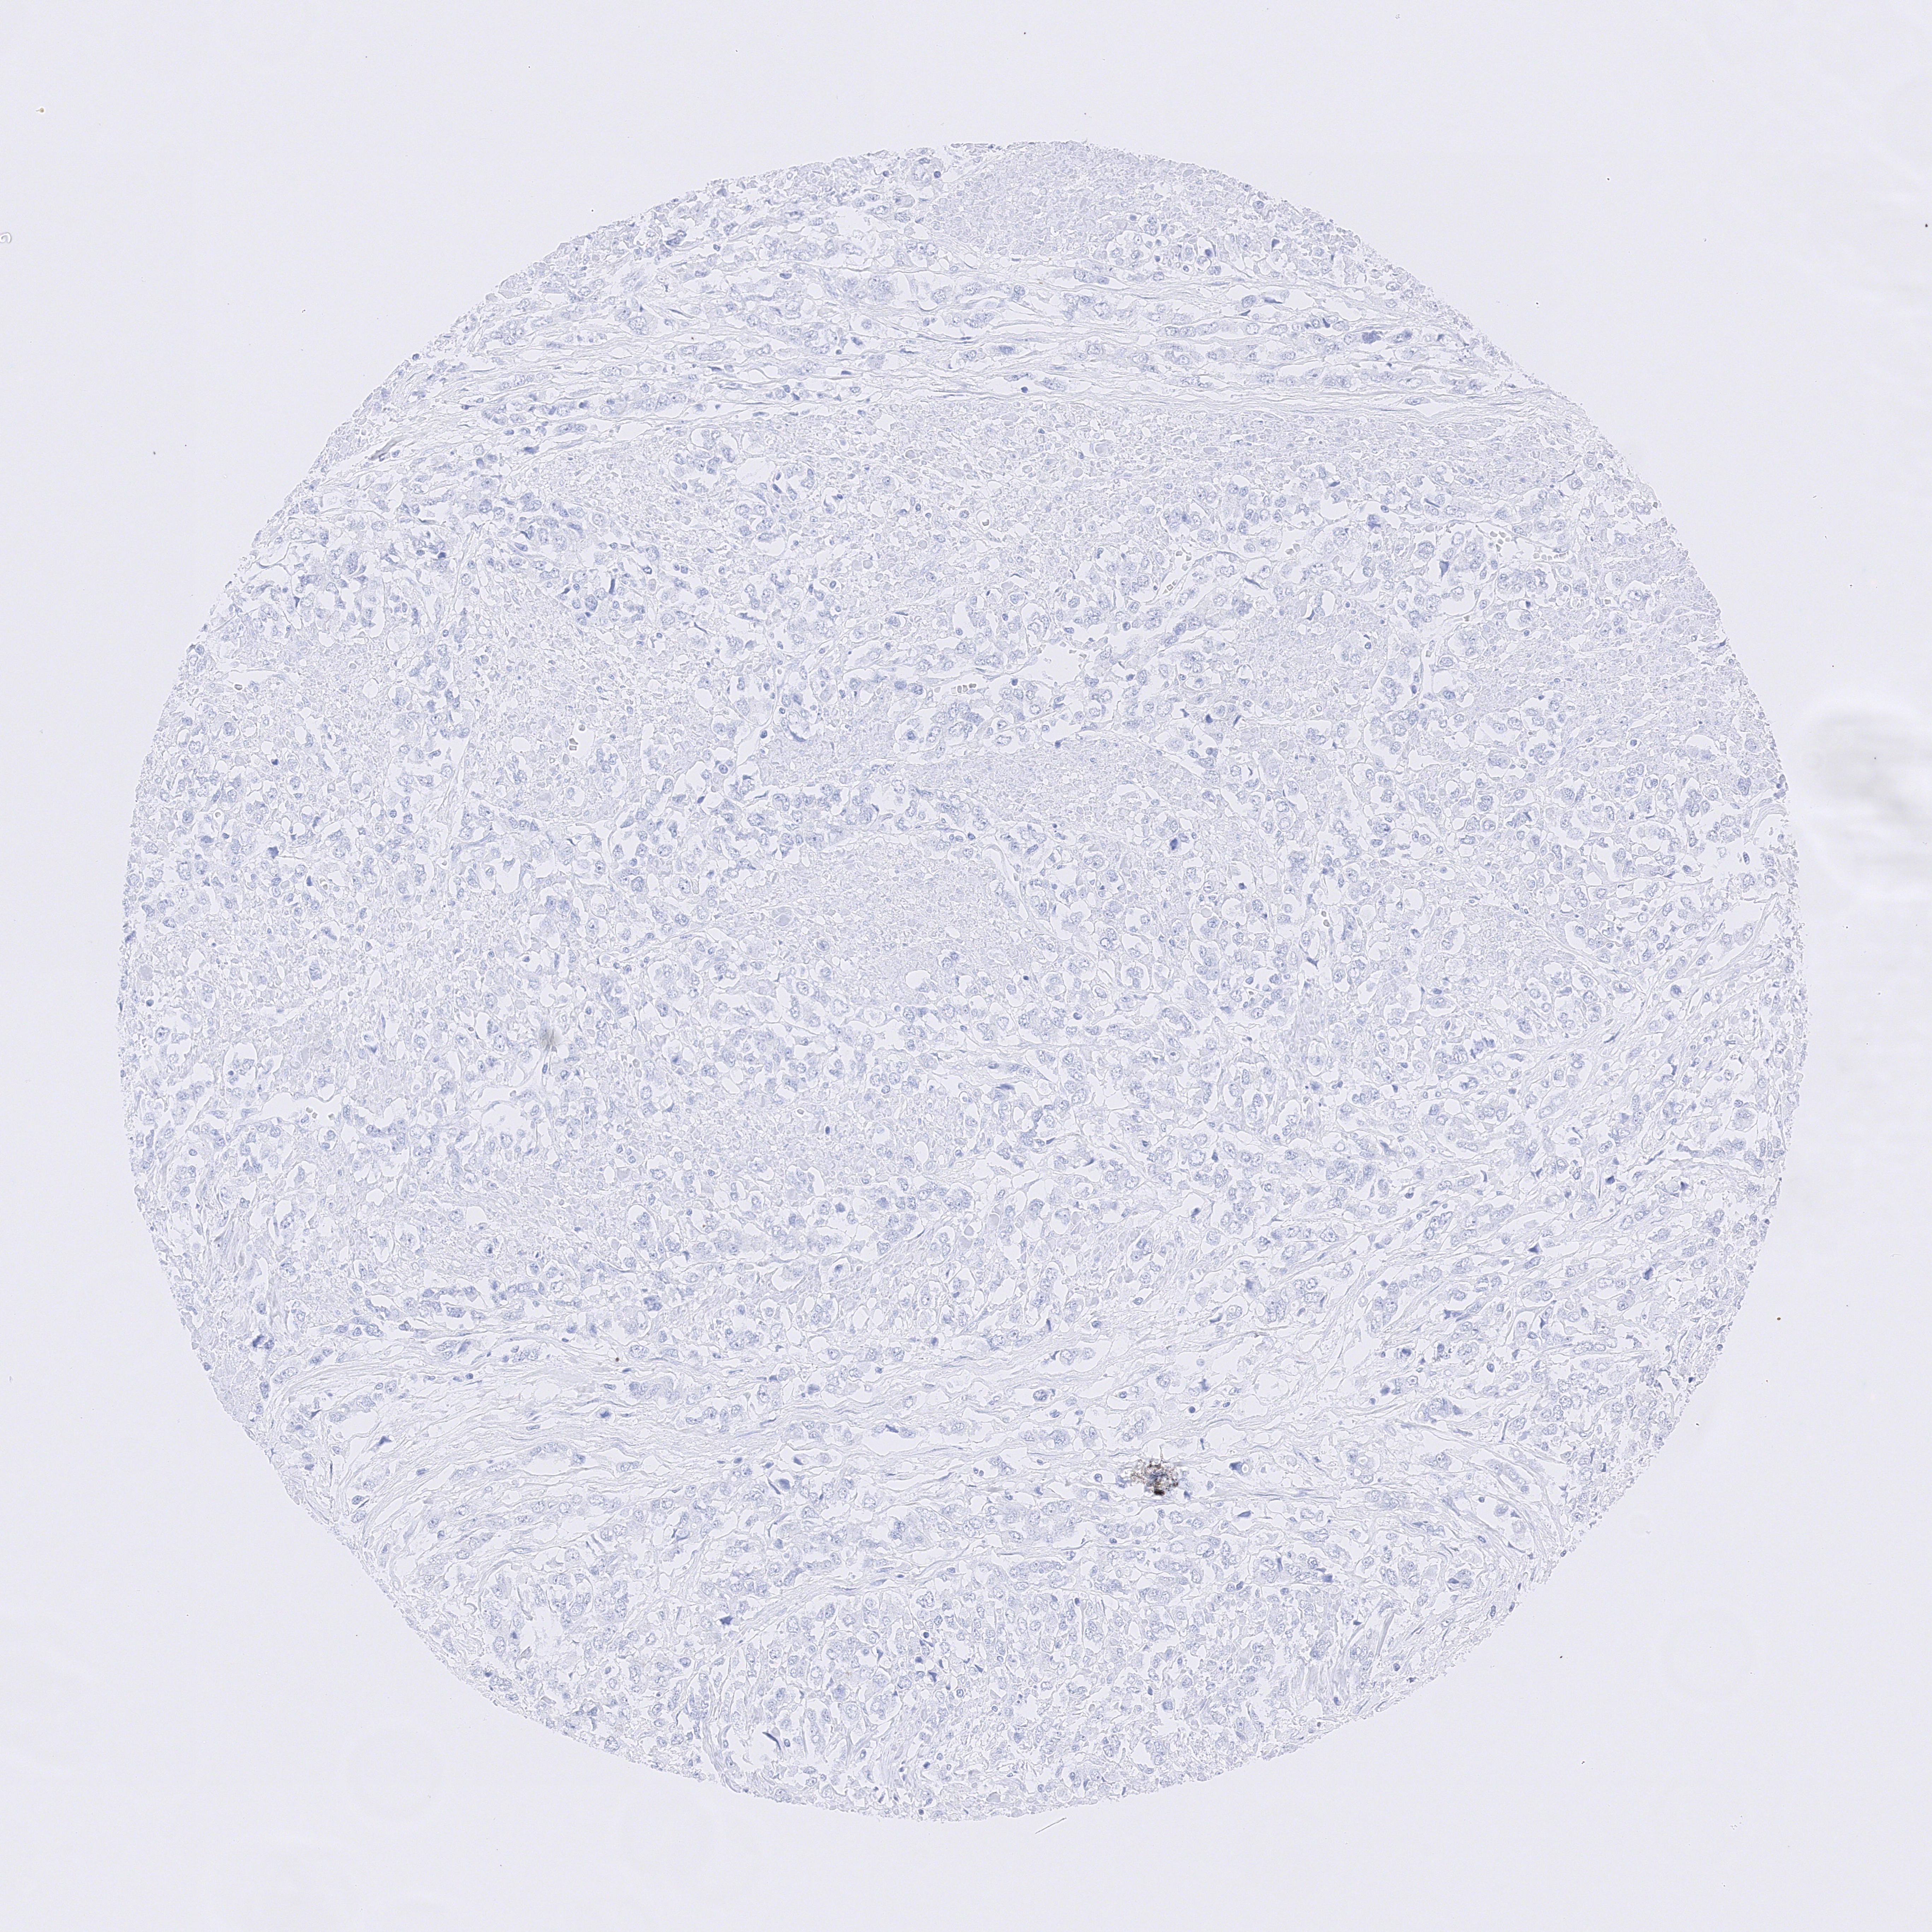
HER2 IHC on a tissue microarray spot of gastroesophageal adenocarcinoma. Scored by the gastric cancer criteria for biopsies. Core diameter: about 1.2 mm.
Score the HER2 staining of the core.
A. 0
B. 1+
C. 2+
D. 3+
A. 0